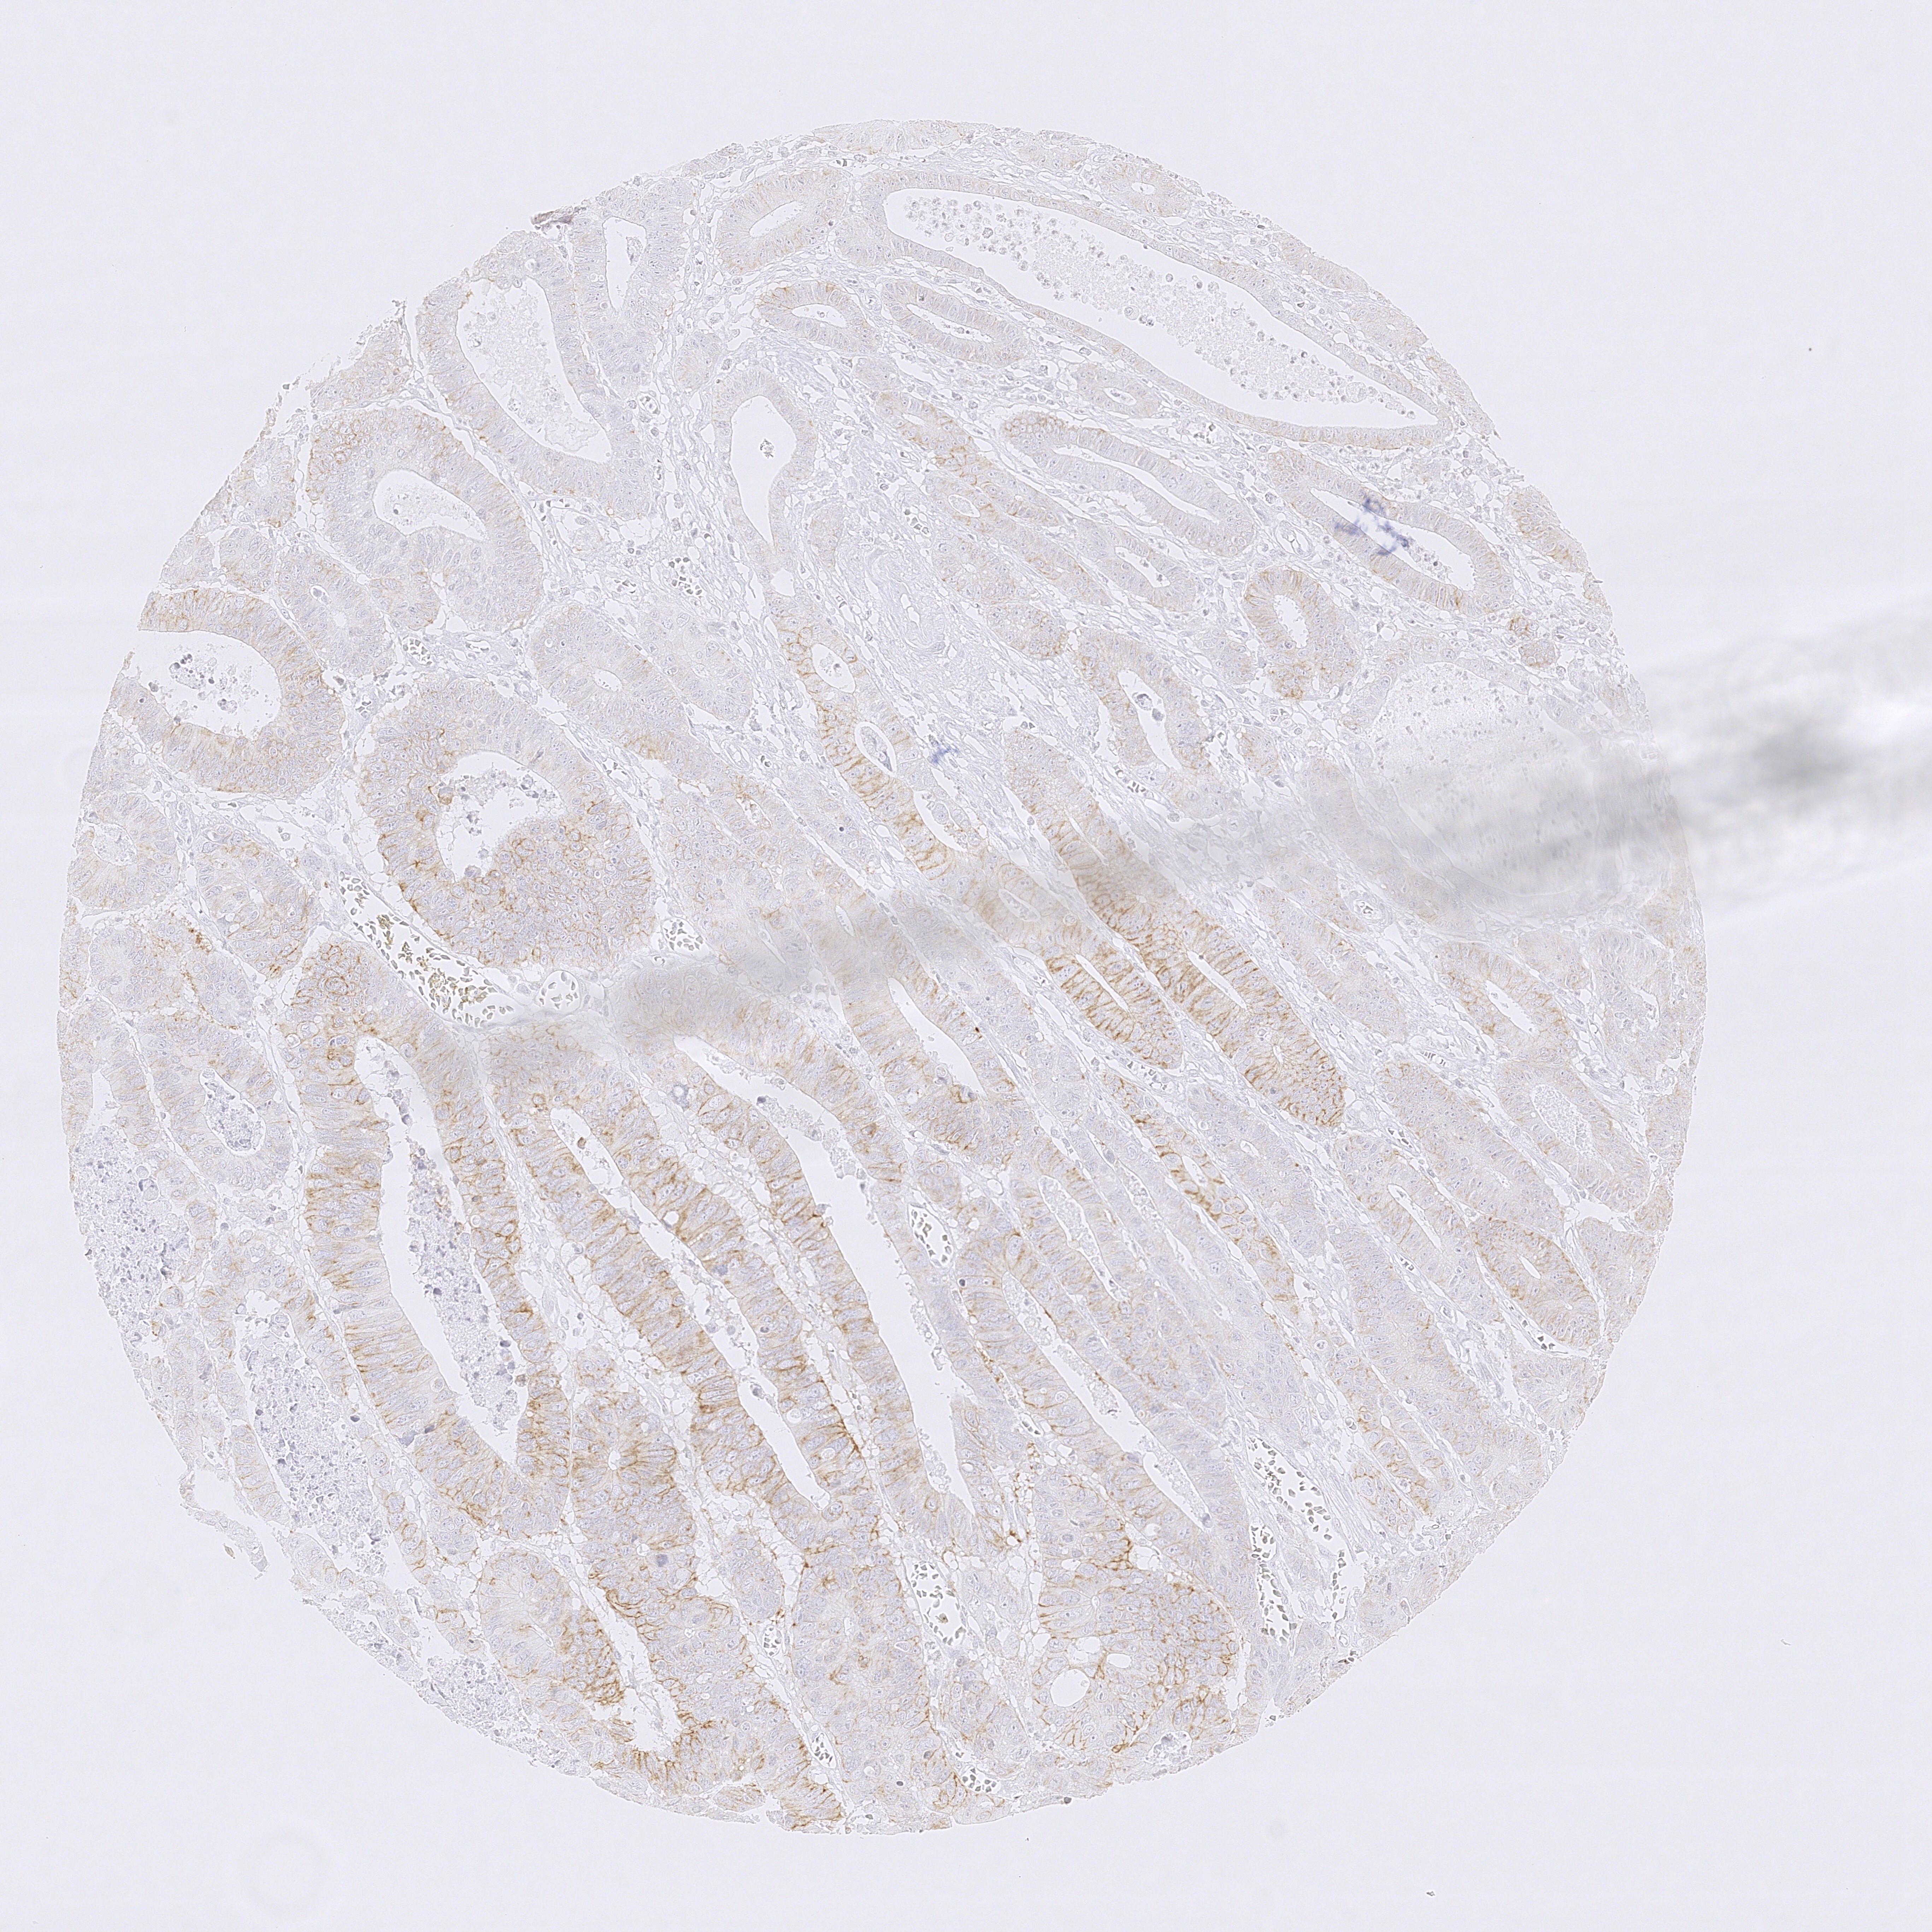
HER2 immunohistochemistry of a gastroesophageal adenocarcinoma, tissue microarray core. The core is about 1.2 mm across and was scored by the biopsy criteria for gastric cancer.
Score 2+, which is equivocal.
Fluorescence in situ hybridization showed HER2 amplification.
Final HER2 status: positive.